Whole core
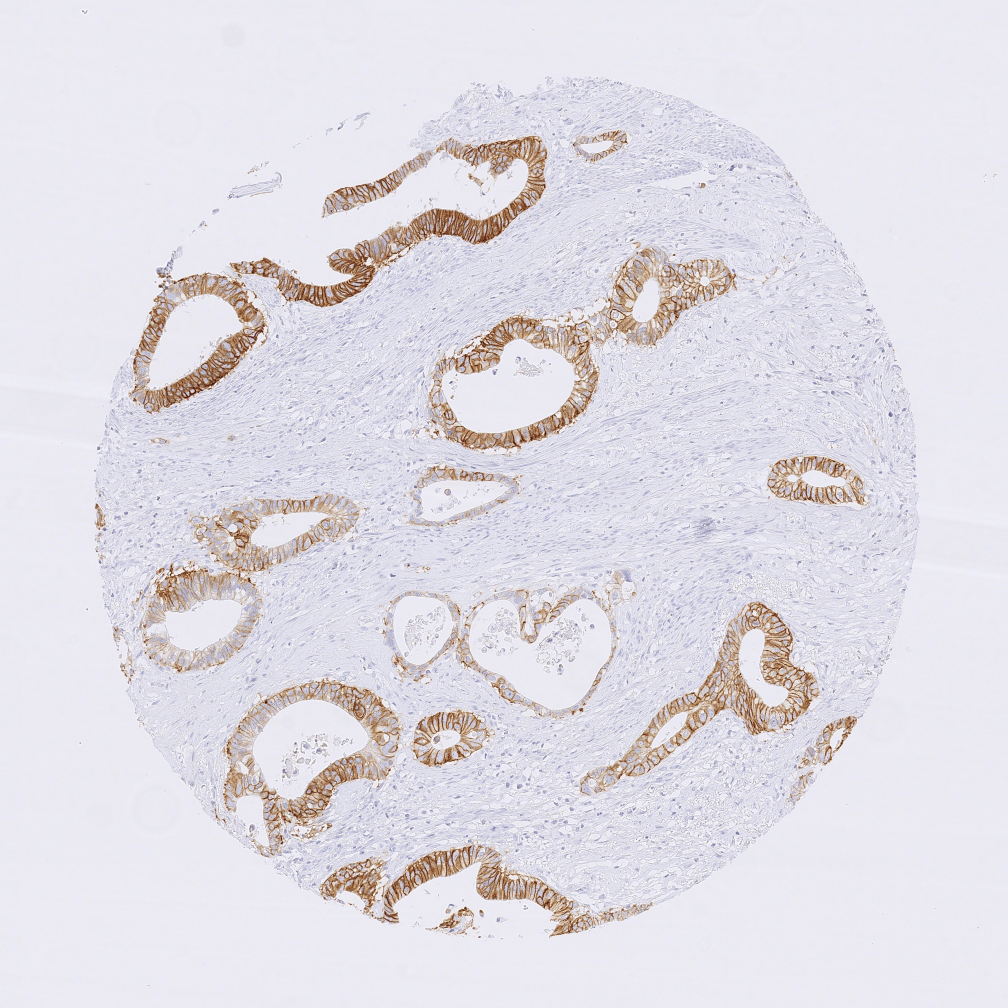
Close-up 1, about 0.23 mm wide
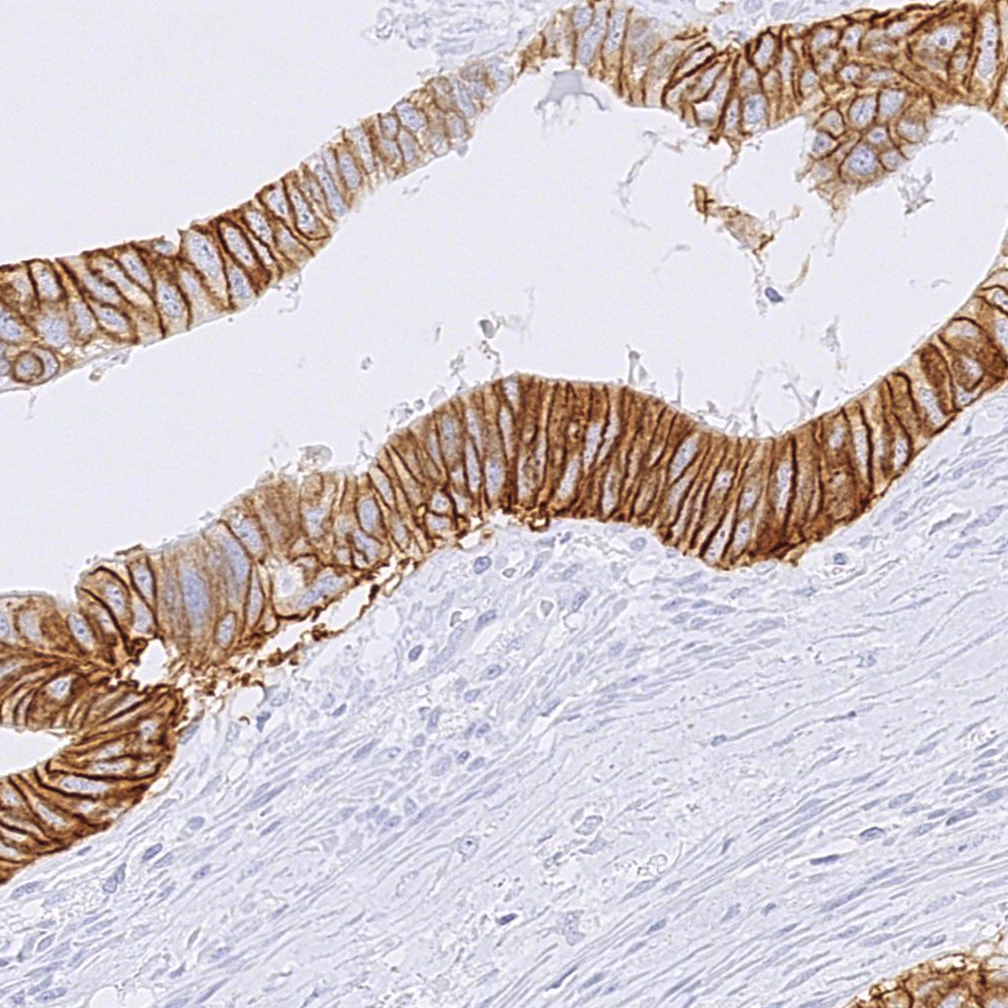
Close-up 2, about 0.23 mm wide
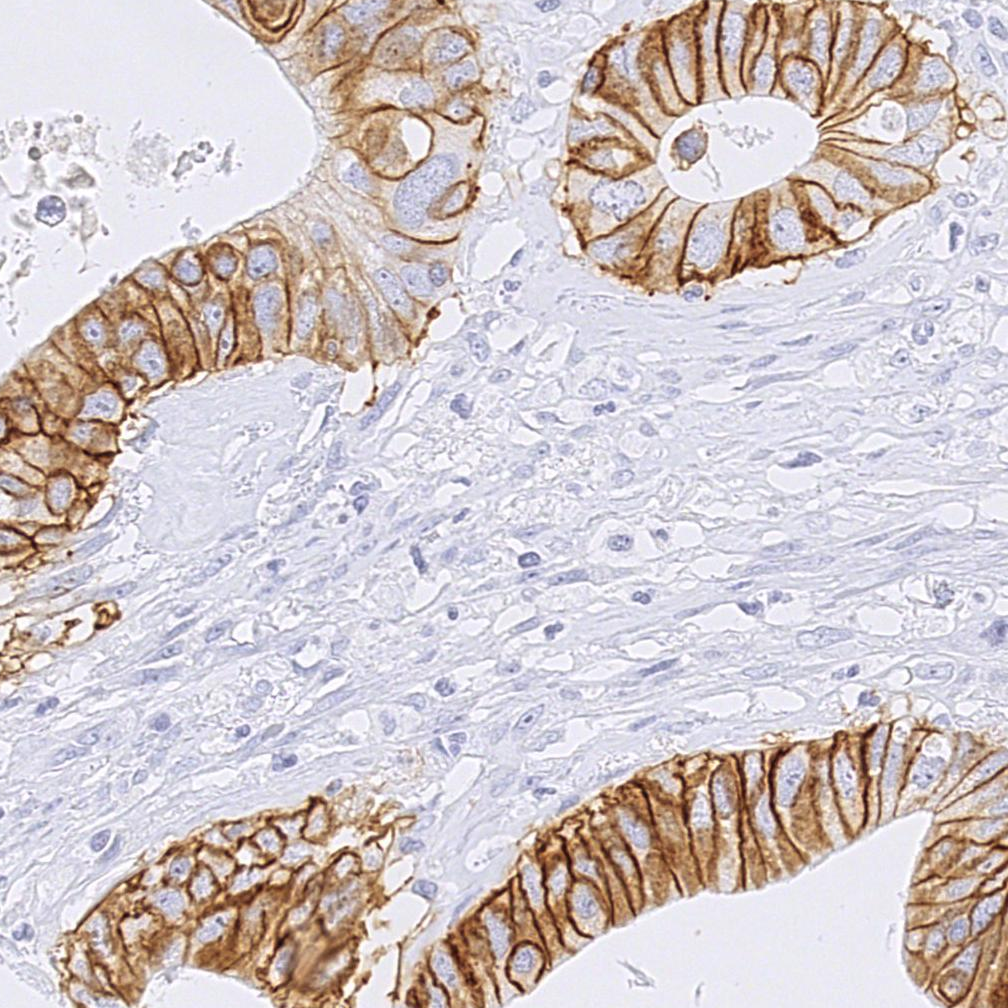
Gastroesophageal adenocarcinoma stained for HER2.
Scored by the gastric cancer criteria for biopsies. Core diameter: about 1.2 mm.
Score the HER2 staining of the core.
IHC score: 3+ (positive).